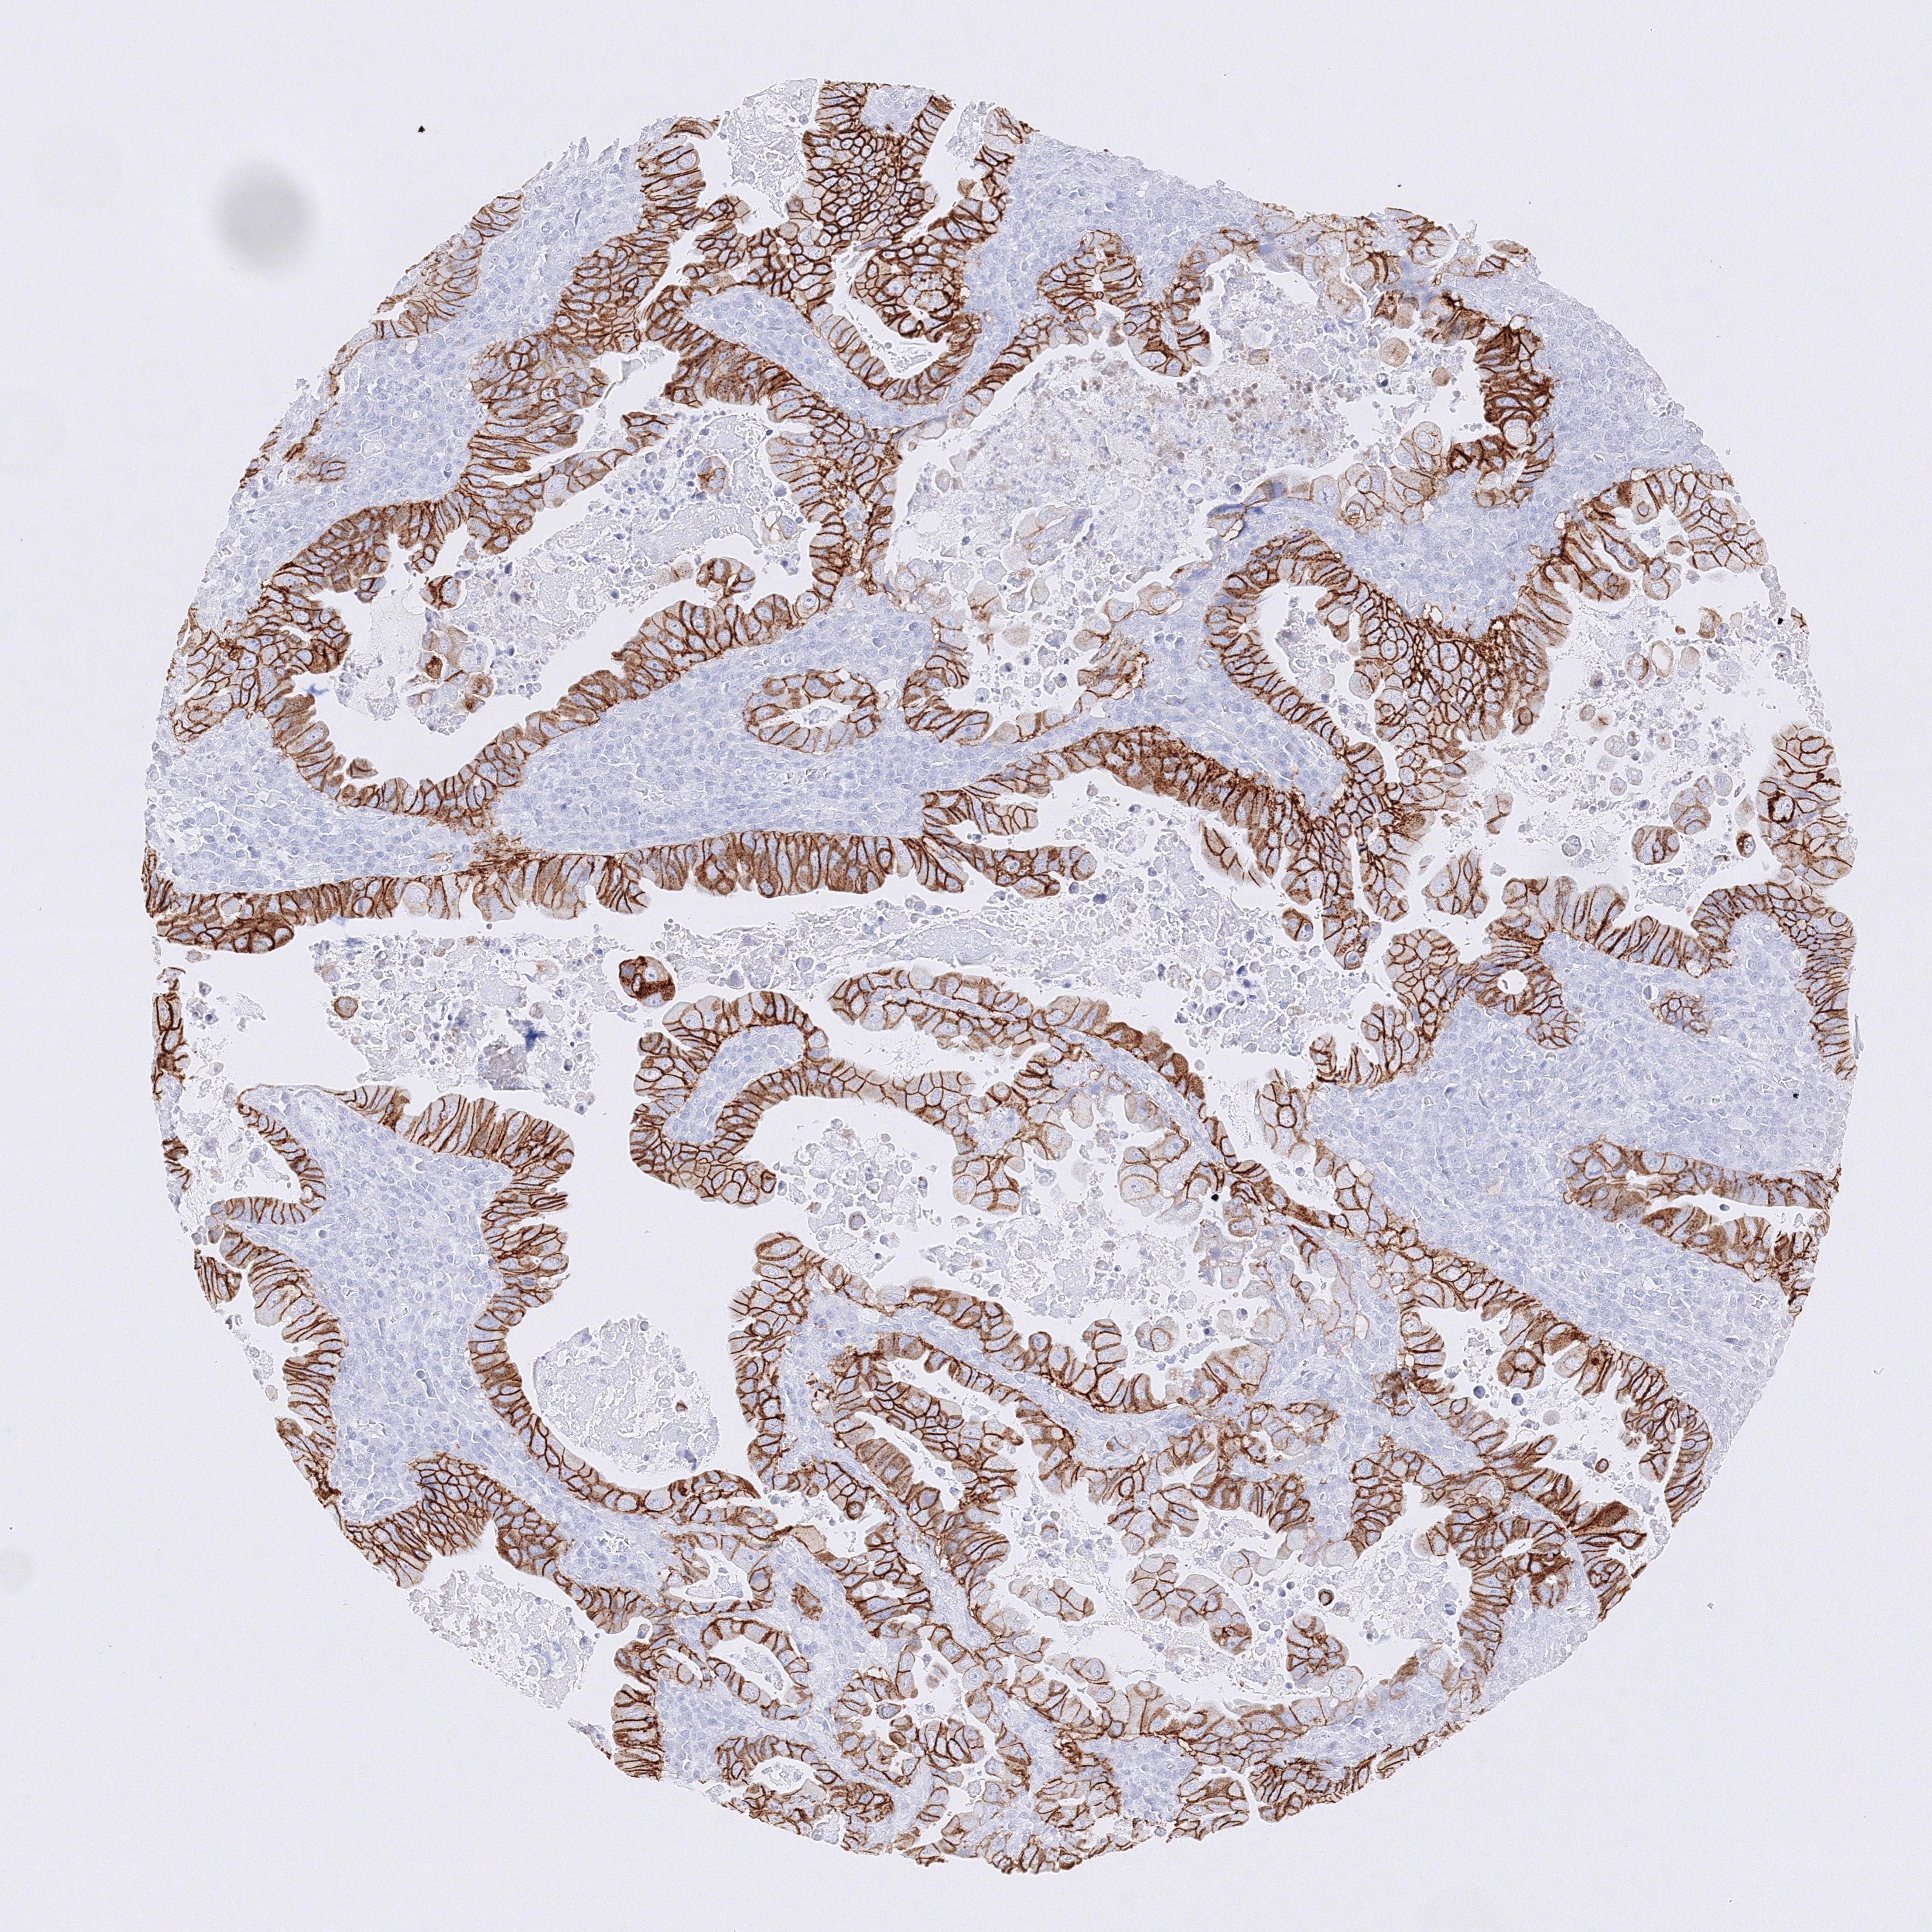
HER2 immunohistochemistry of a gastroesophageal adenocarcinoma, tissue microarray core.
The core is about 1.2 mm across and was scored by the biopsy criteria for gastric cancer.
Positive for HER2 by immunohistochemistry (score 3+).